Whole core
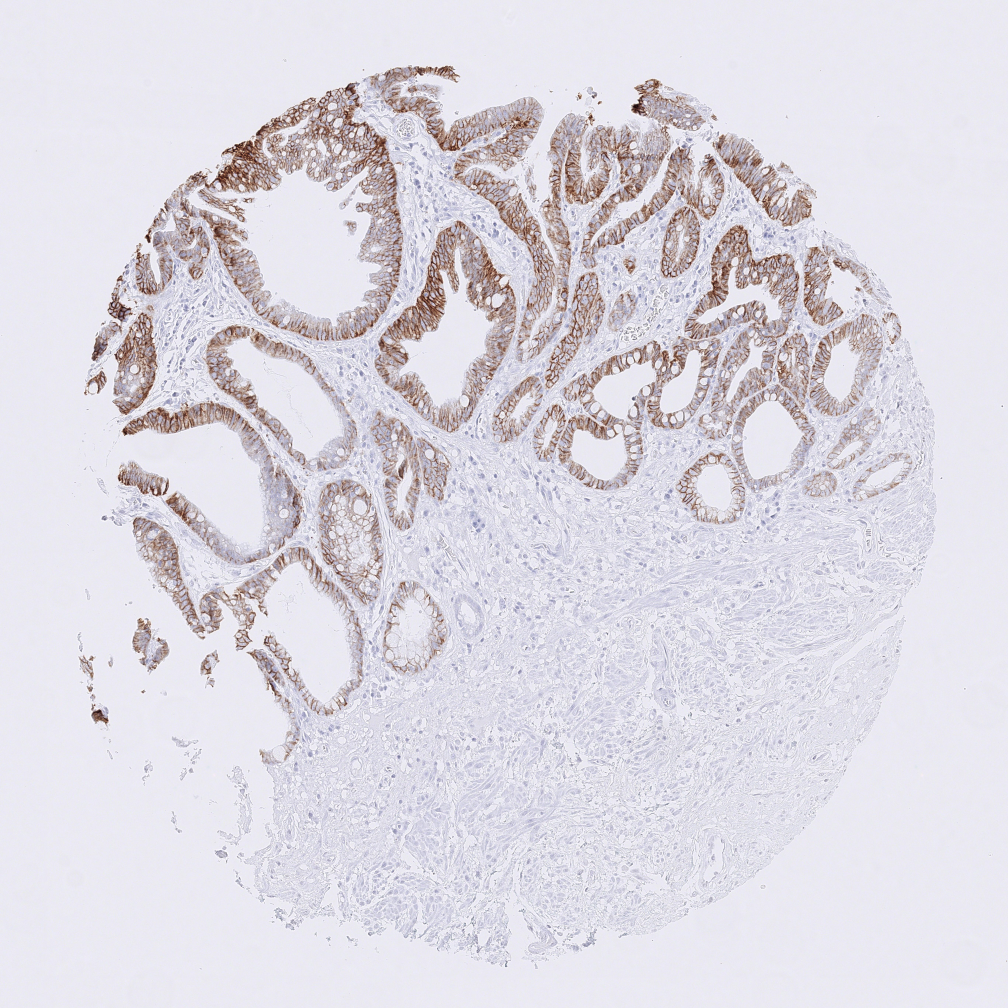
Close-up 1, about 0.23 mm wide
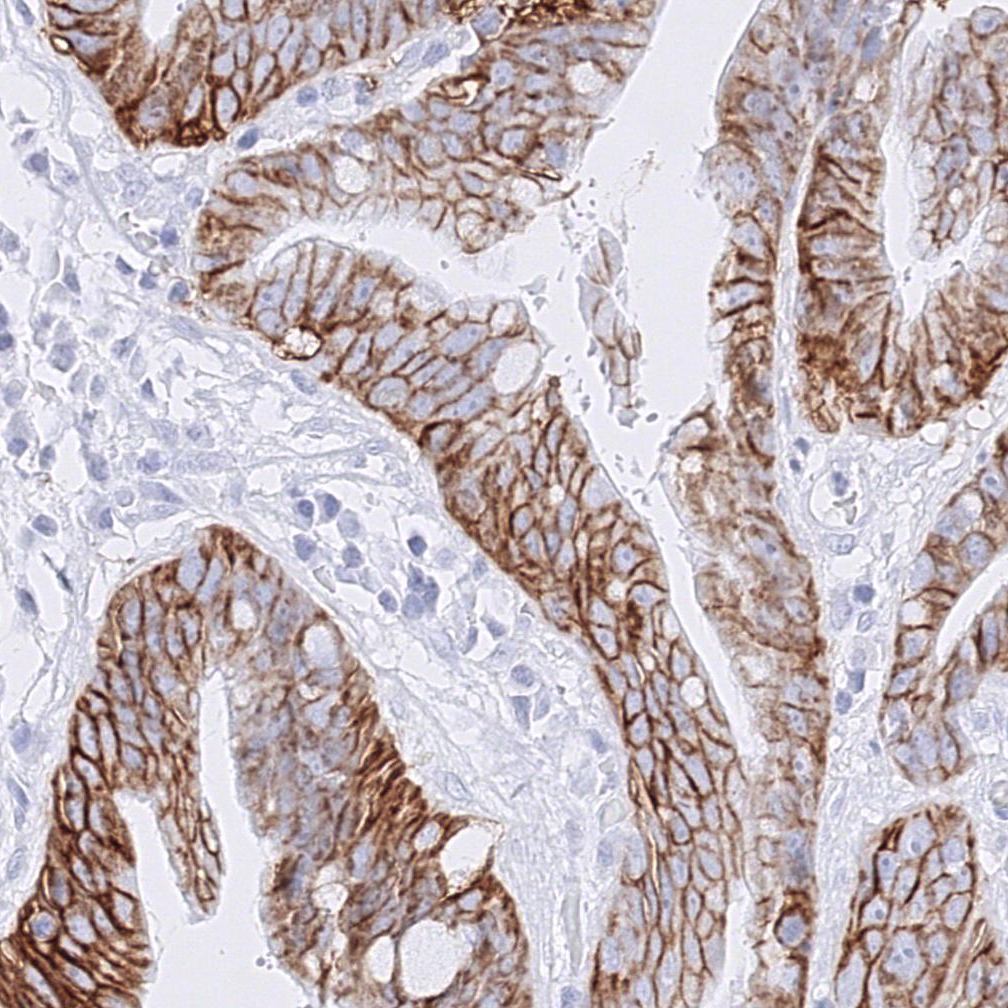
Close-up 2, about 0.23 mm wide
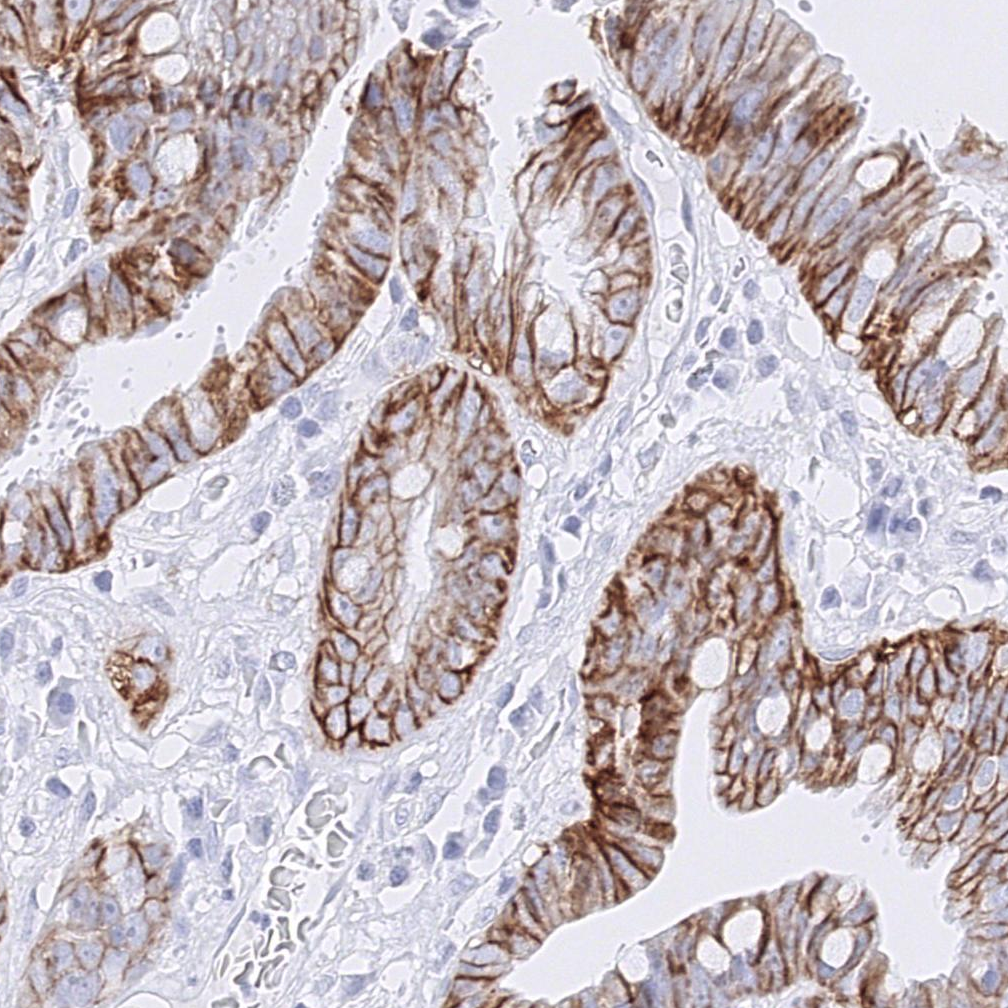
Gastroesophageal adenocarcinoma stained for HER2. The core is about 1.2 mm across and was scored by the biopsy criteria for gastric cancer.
IHC score: 3+
Interpretation: positive